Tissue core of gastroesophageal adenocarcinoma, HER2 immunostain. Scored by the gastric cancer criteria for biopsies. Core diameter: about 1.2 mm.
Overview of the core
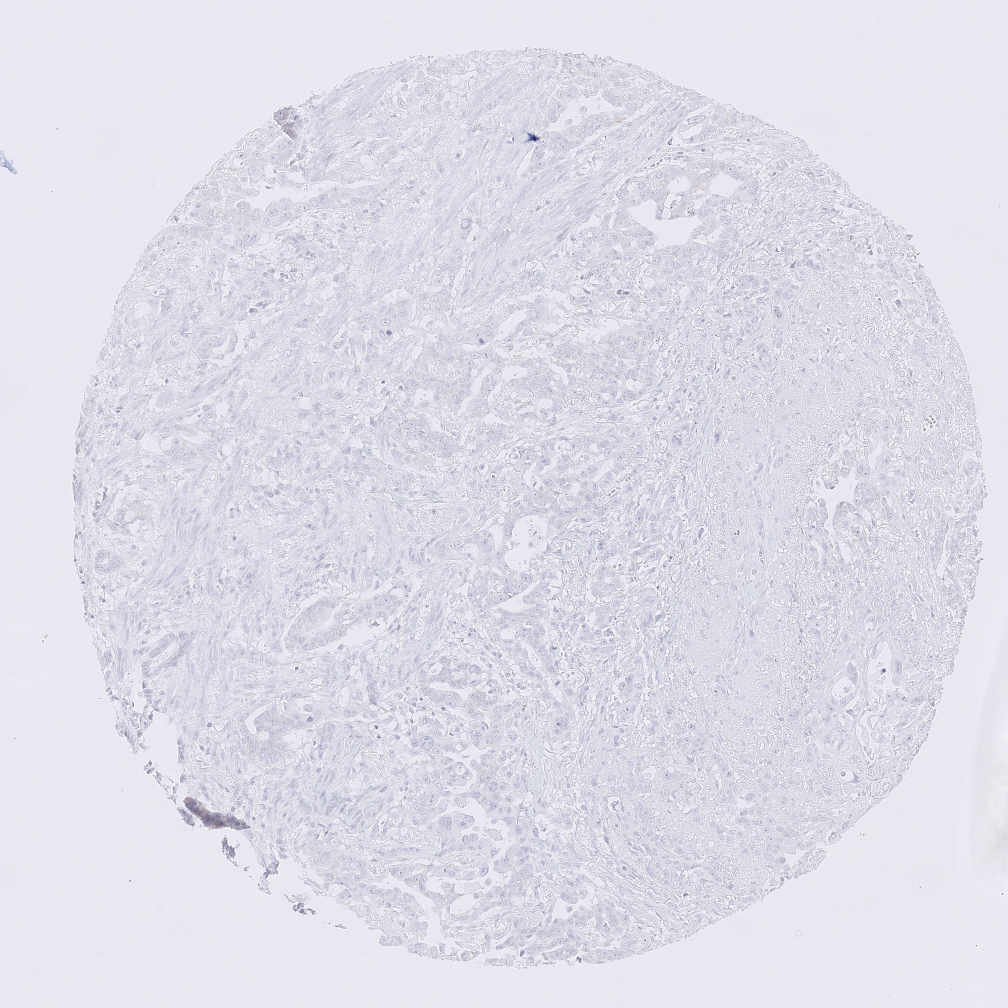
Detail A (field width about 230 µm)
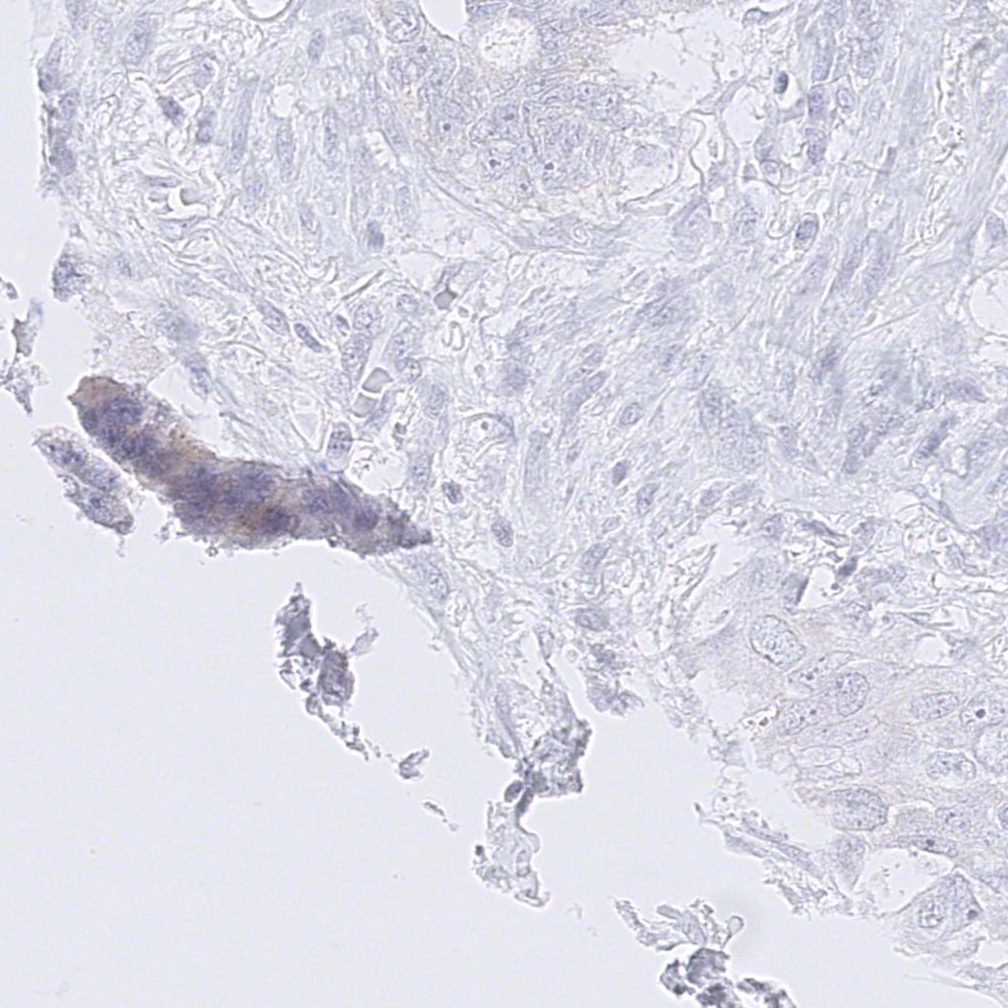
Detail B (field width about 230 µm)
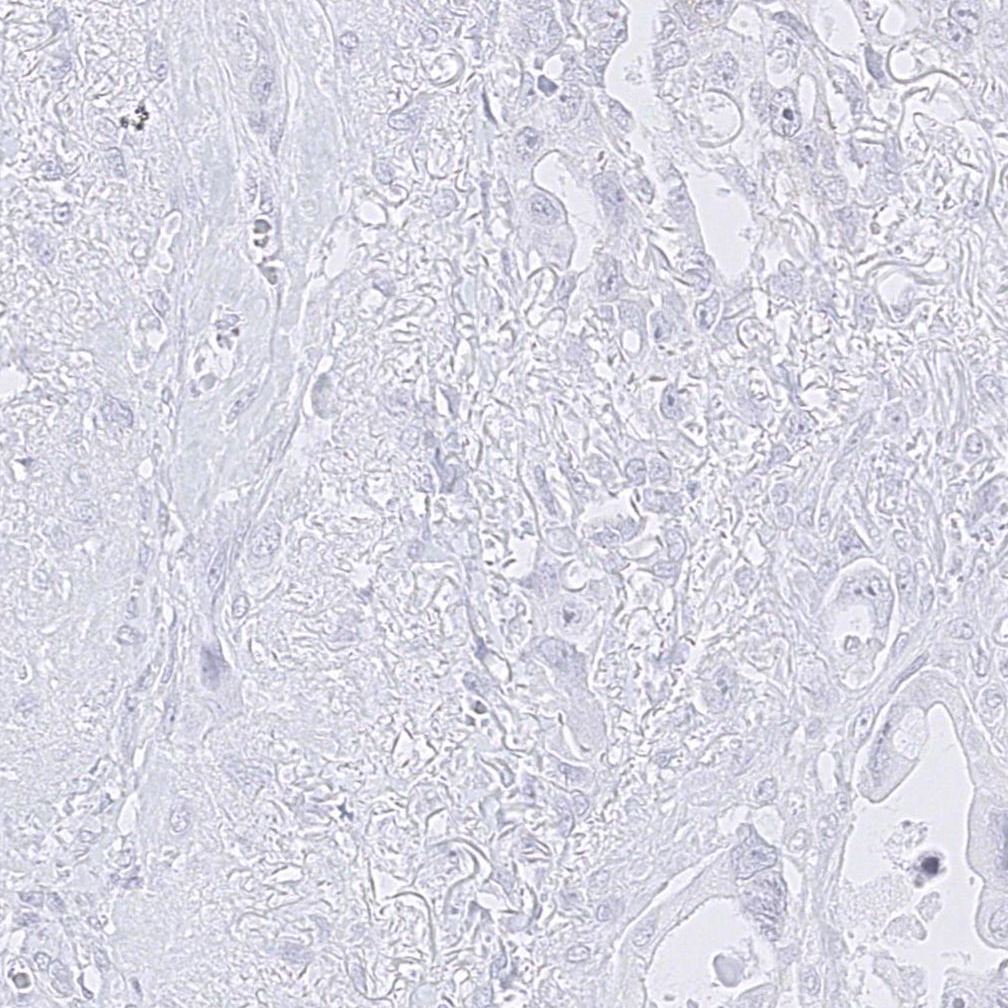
HER2 IHC score: 0, negative. This score means no group of 5 or more tumor cells with membrane staining.